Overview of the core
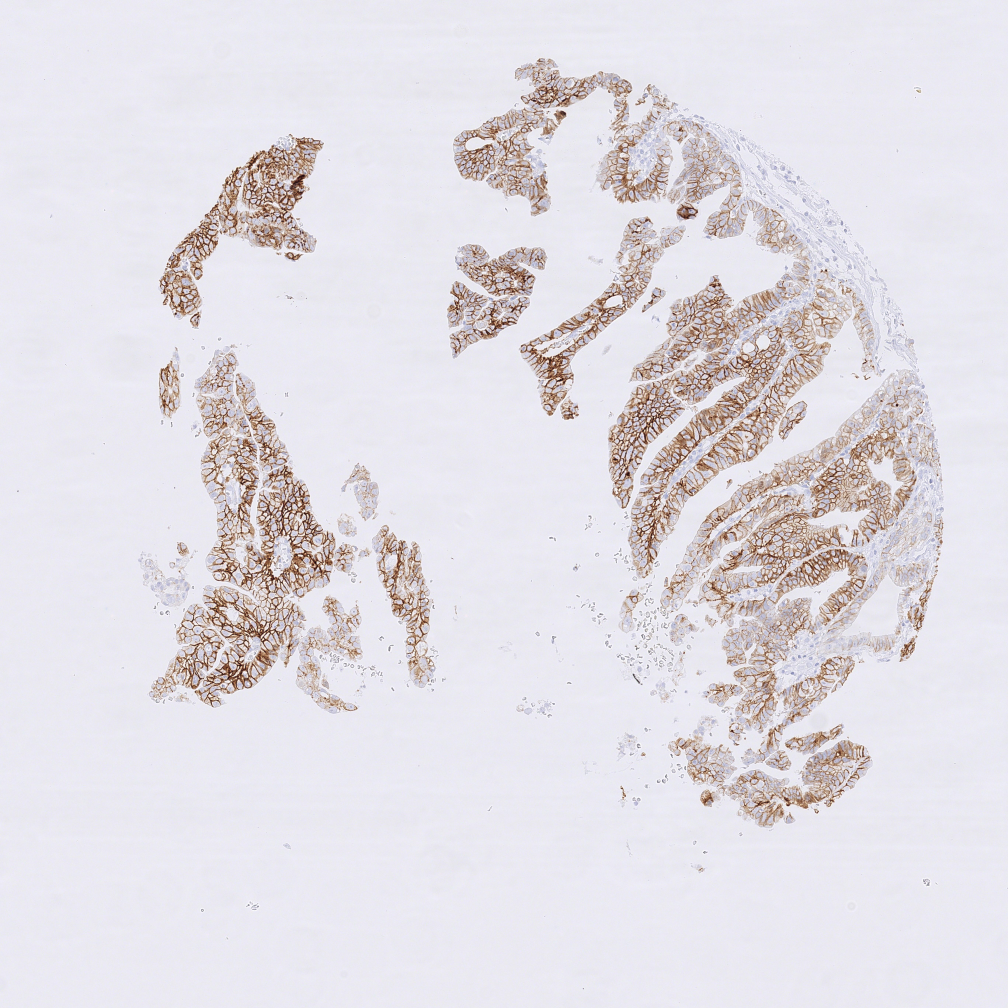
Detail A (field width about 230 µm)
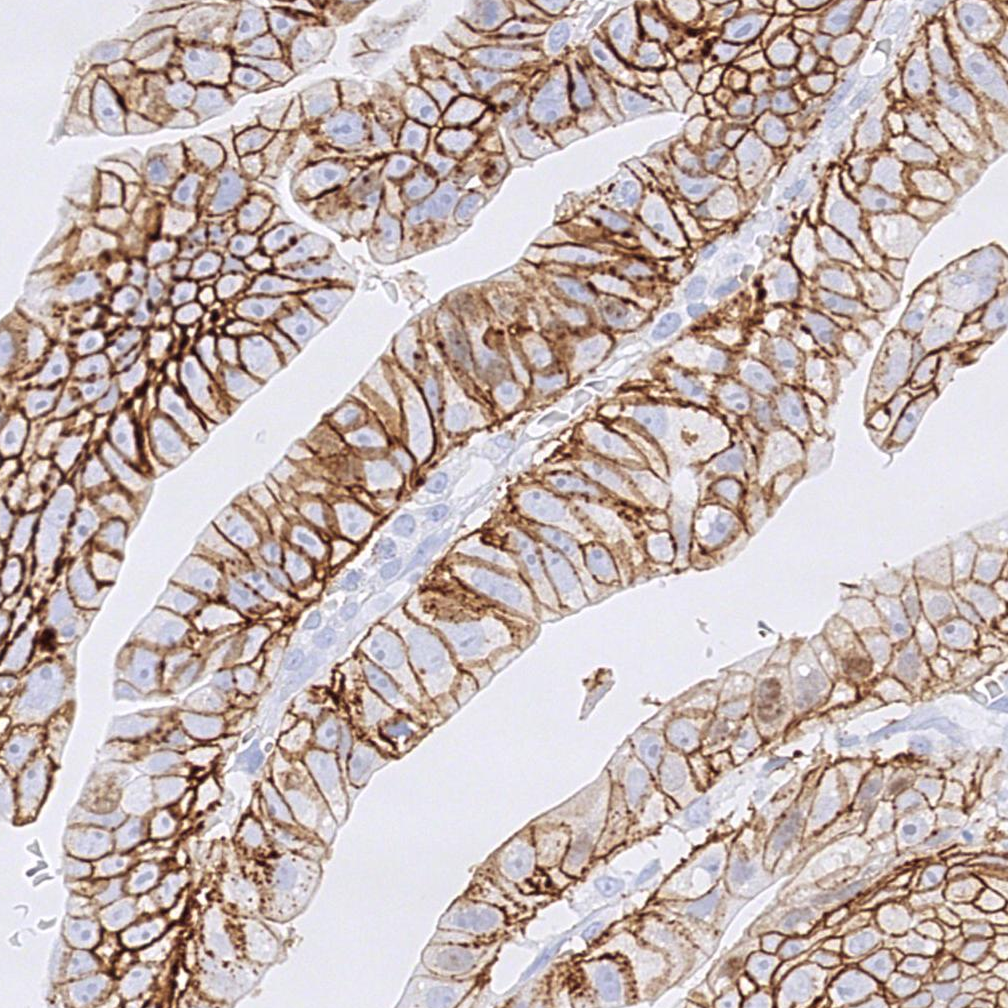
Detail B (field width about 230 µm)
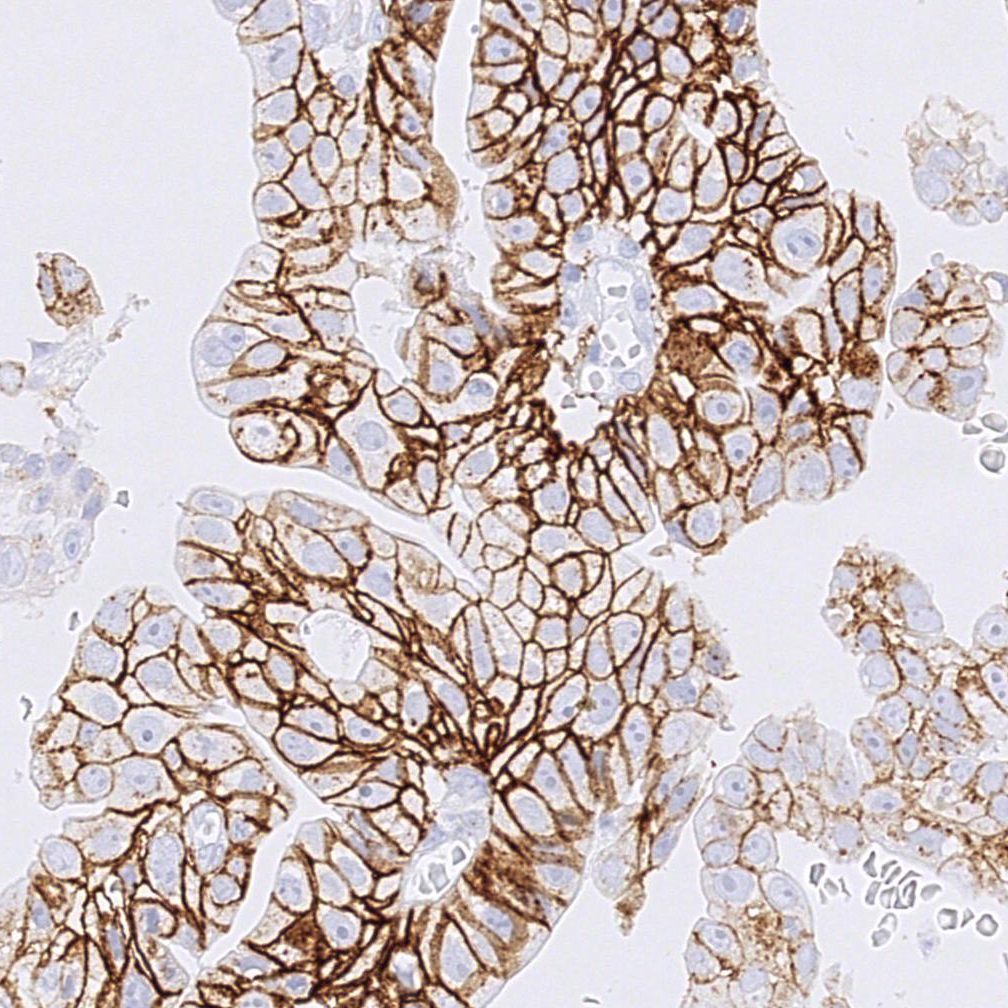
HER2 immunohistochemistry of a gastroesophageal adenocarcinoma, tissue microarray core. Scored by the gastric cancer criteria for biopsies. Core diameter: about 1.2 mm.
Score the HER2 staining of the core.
Score 3+, which is positive.